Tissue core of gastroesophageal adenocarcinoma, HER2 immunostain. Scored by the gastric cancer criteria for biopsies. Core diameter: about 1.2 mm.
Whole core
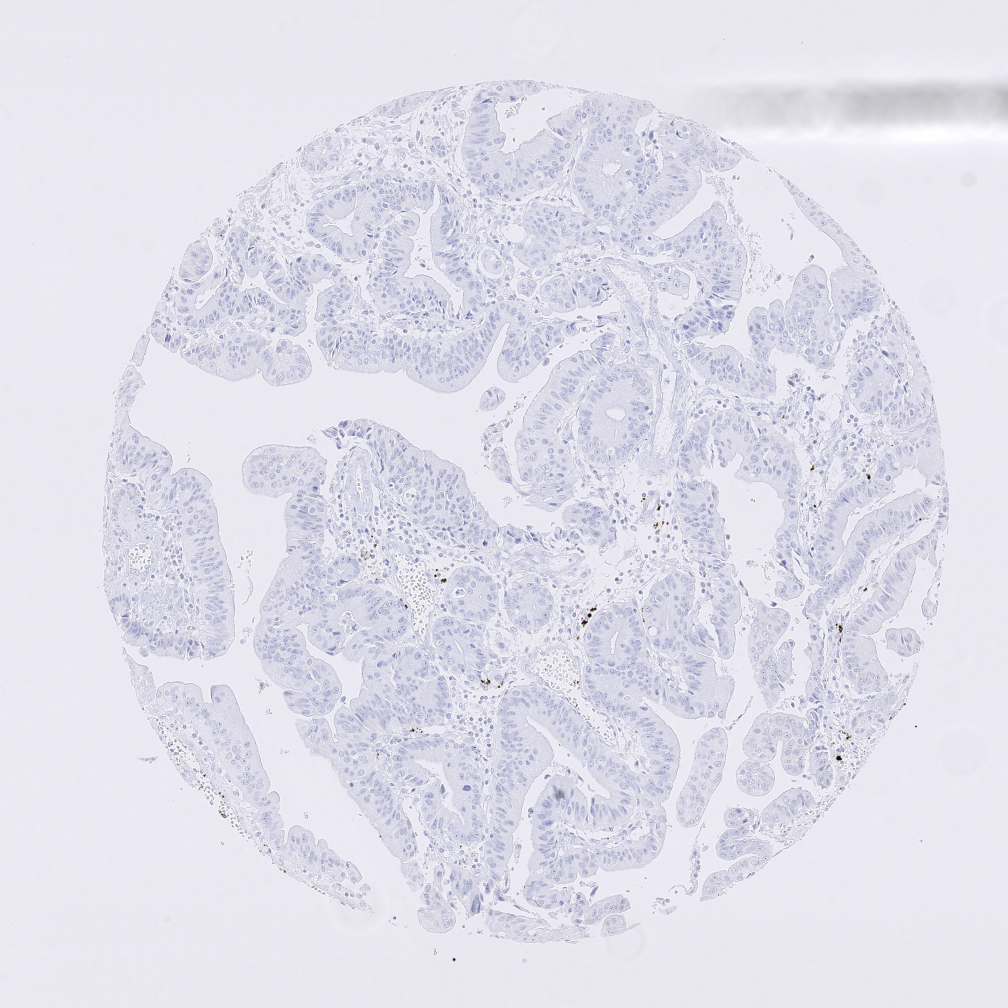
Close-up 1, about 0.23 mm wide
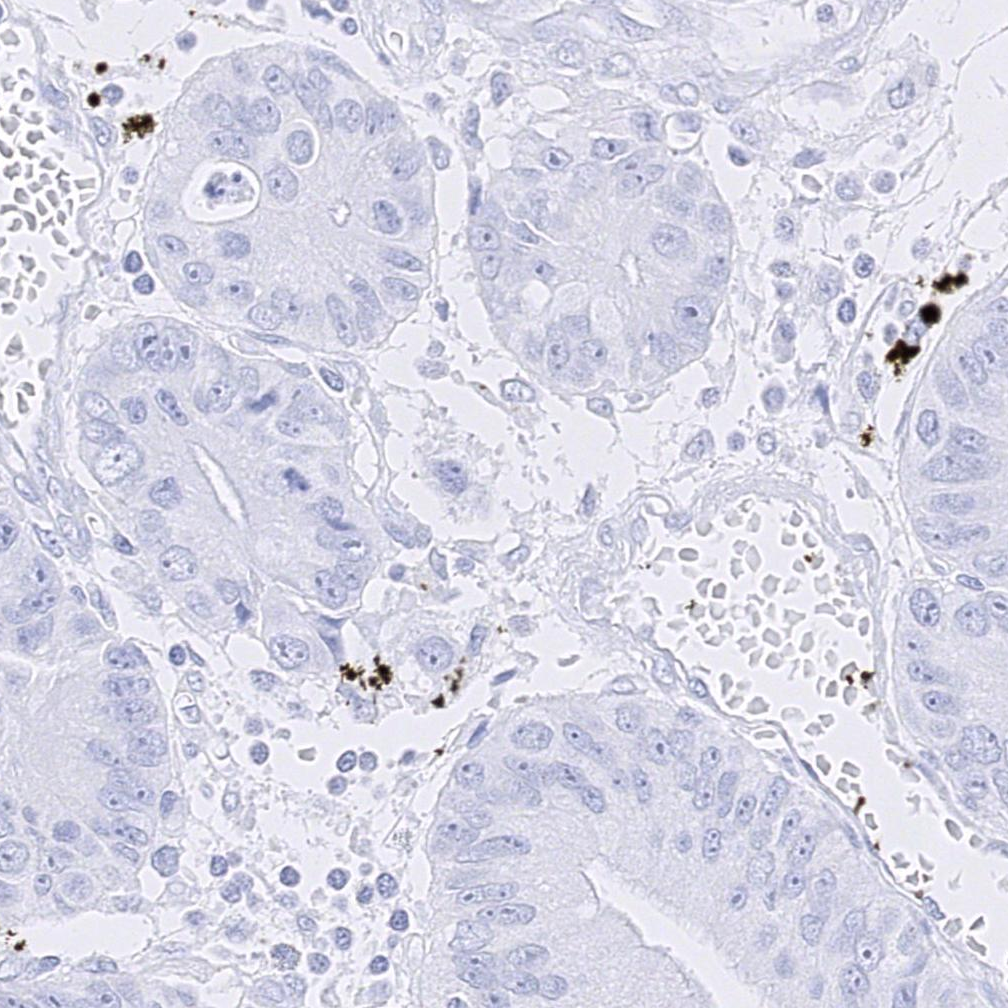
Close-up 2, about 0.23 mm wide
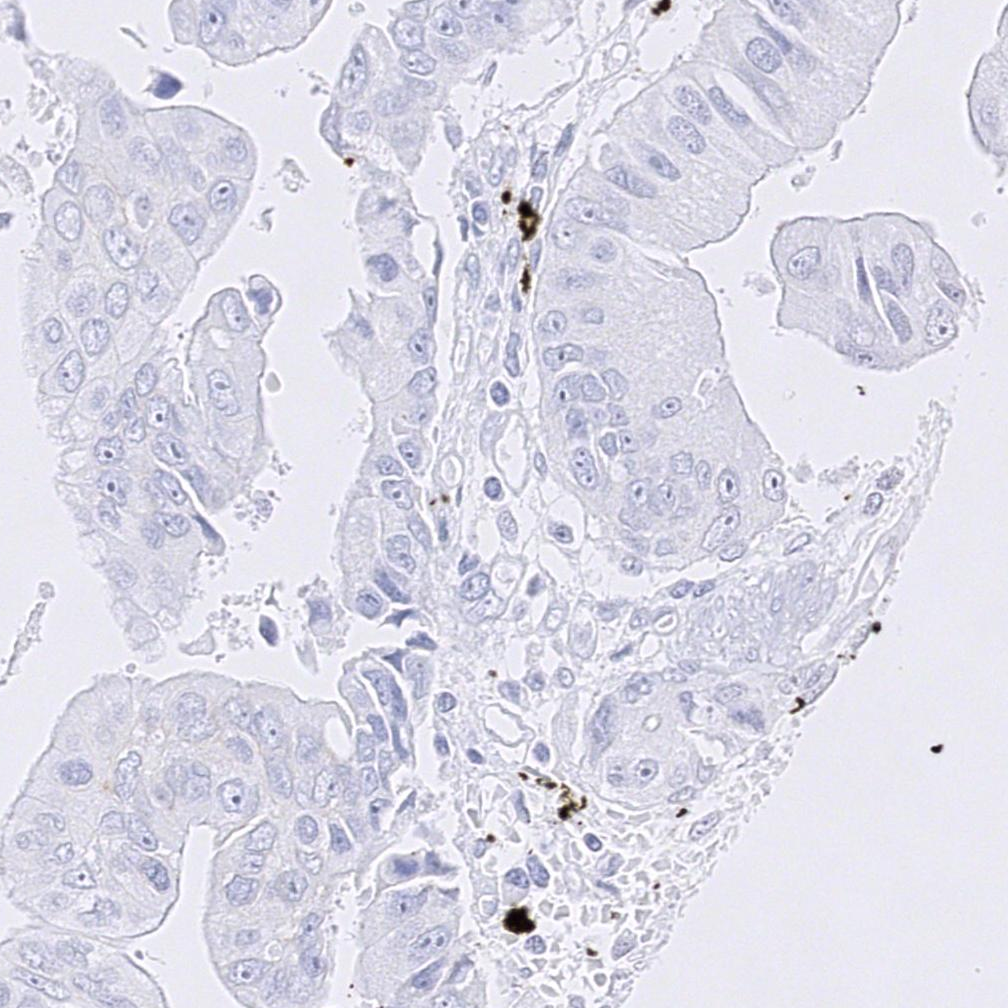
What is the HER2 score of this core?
Score 0, which is negative.